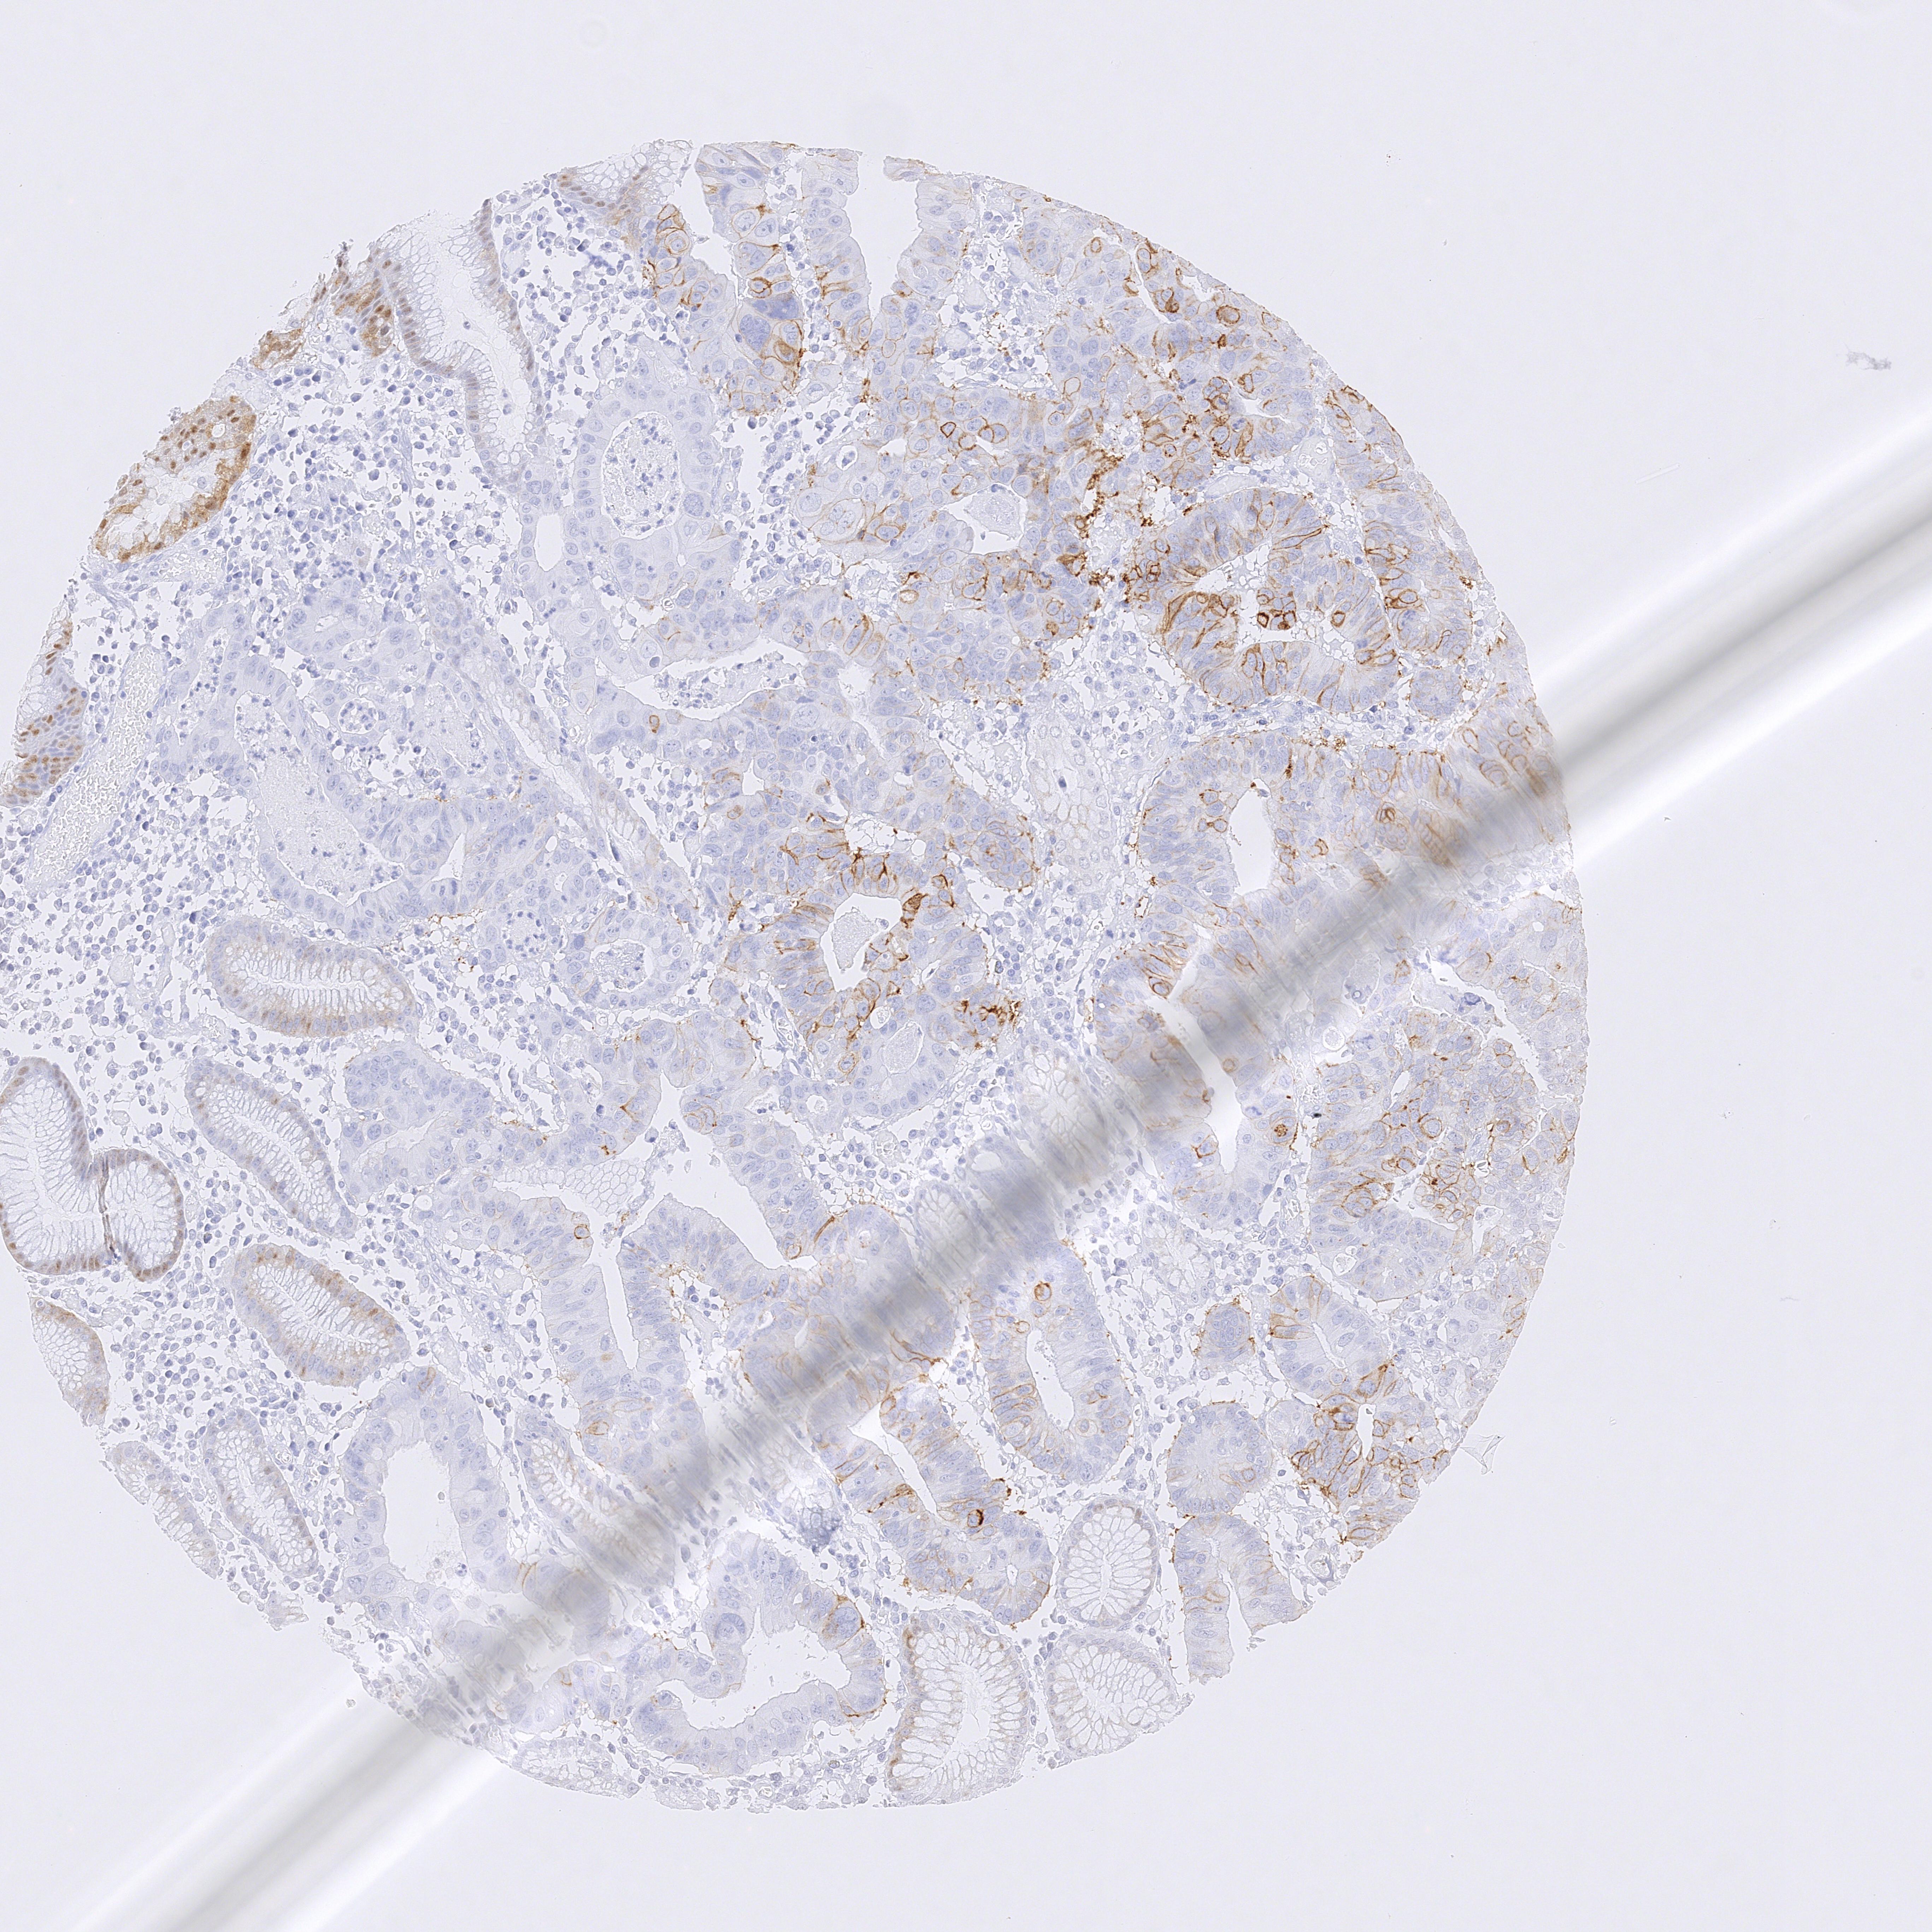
HER2 IHC on a tissue microarray spot of gastroesophageal adenocarcinoma.
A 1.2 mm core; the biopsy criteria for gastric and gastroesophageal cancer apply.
{"her2_score": "2+", "interpretation": "equivocal"}
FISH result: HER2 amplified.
IHC 2+ with this result gives a final HER2 status of positive.